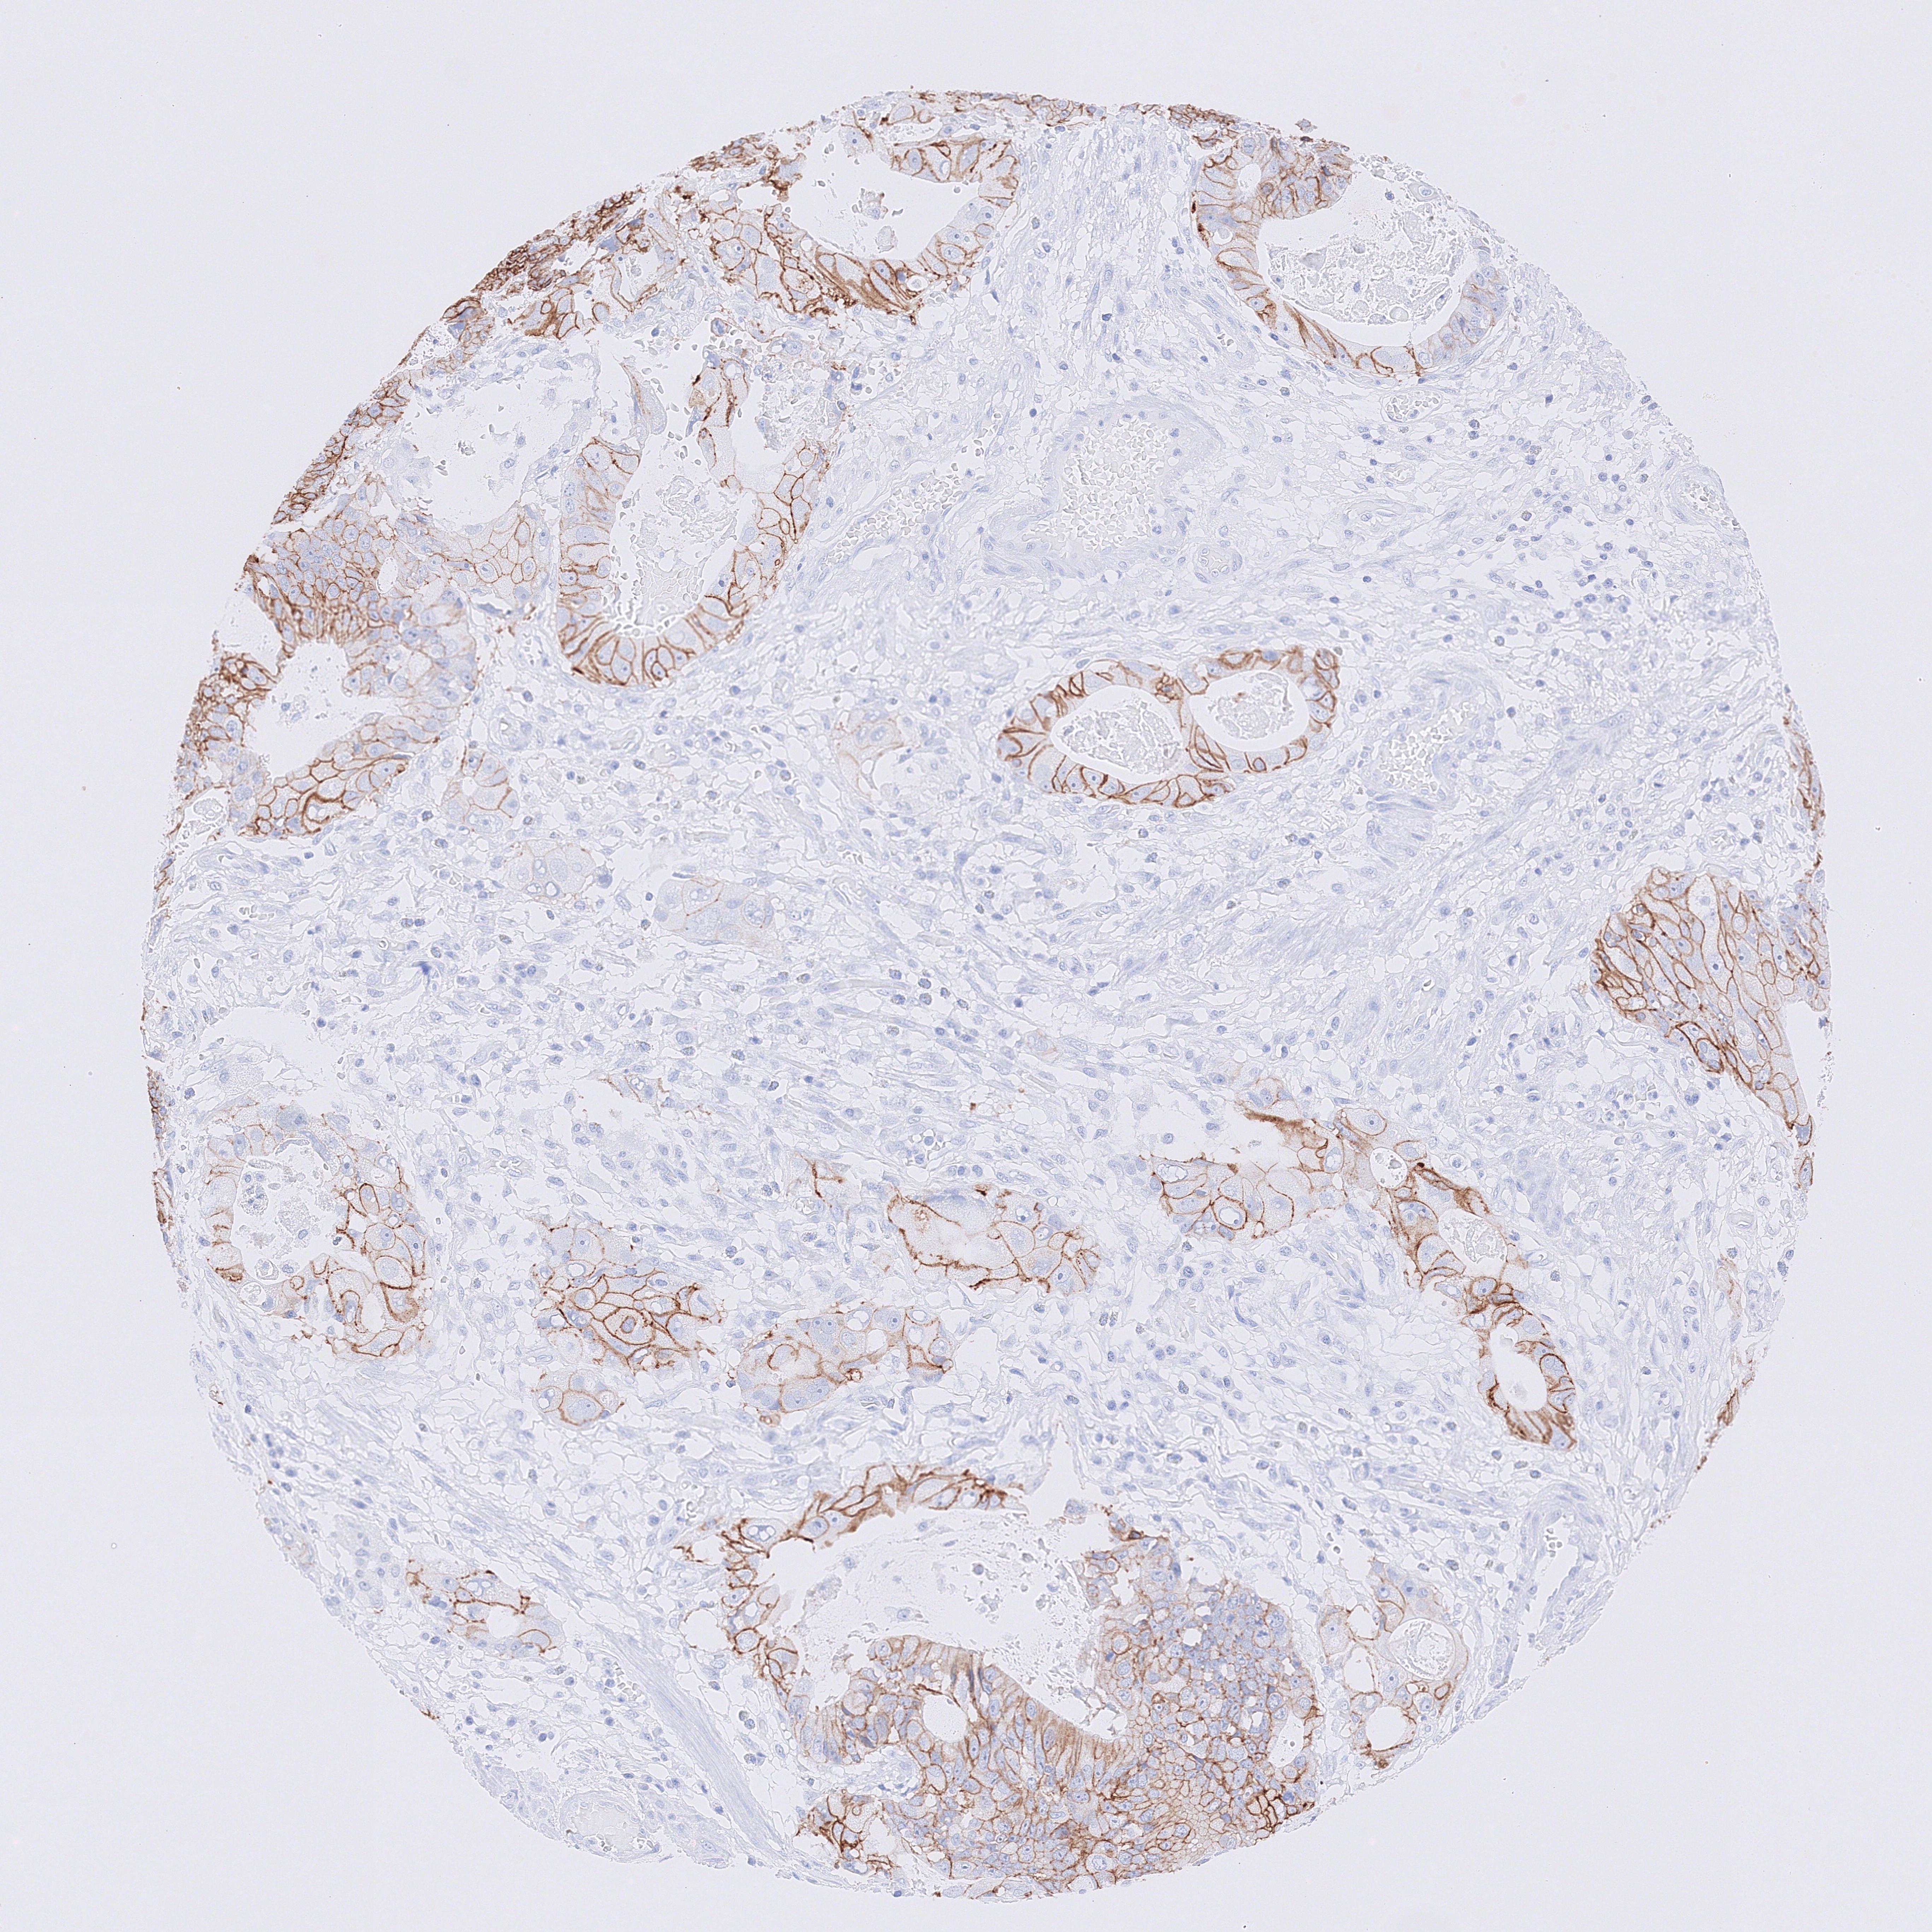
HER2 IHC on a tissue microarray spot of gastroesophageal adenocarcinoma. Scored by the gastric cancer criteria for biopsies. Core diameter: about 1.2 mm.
HER2 IHC score: 3+
Interpretation: positive